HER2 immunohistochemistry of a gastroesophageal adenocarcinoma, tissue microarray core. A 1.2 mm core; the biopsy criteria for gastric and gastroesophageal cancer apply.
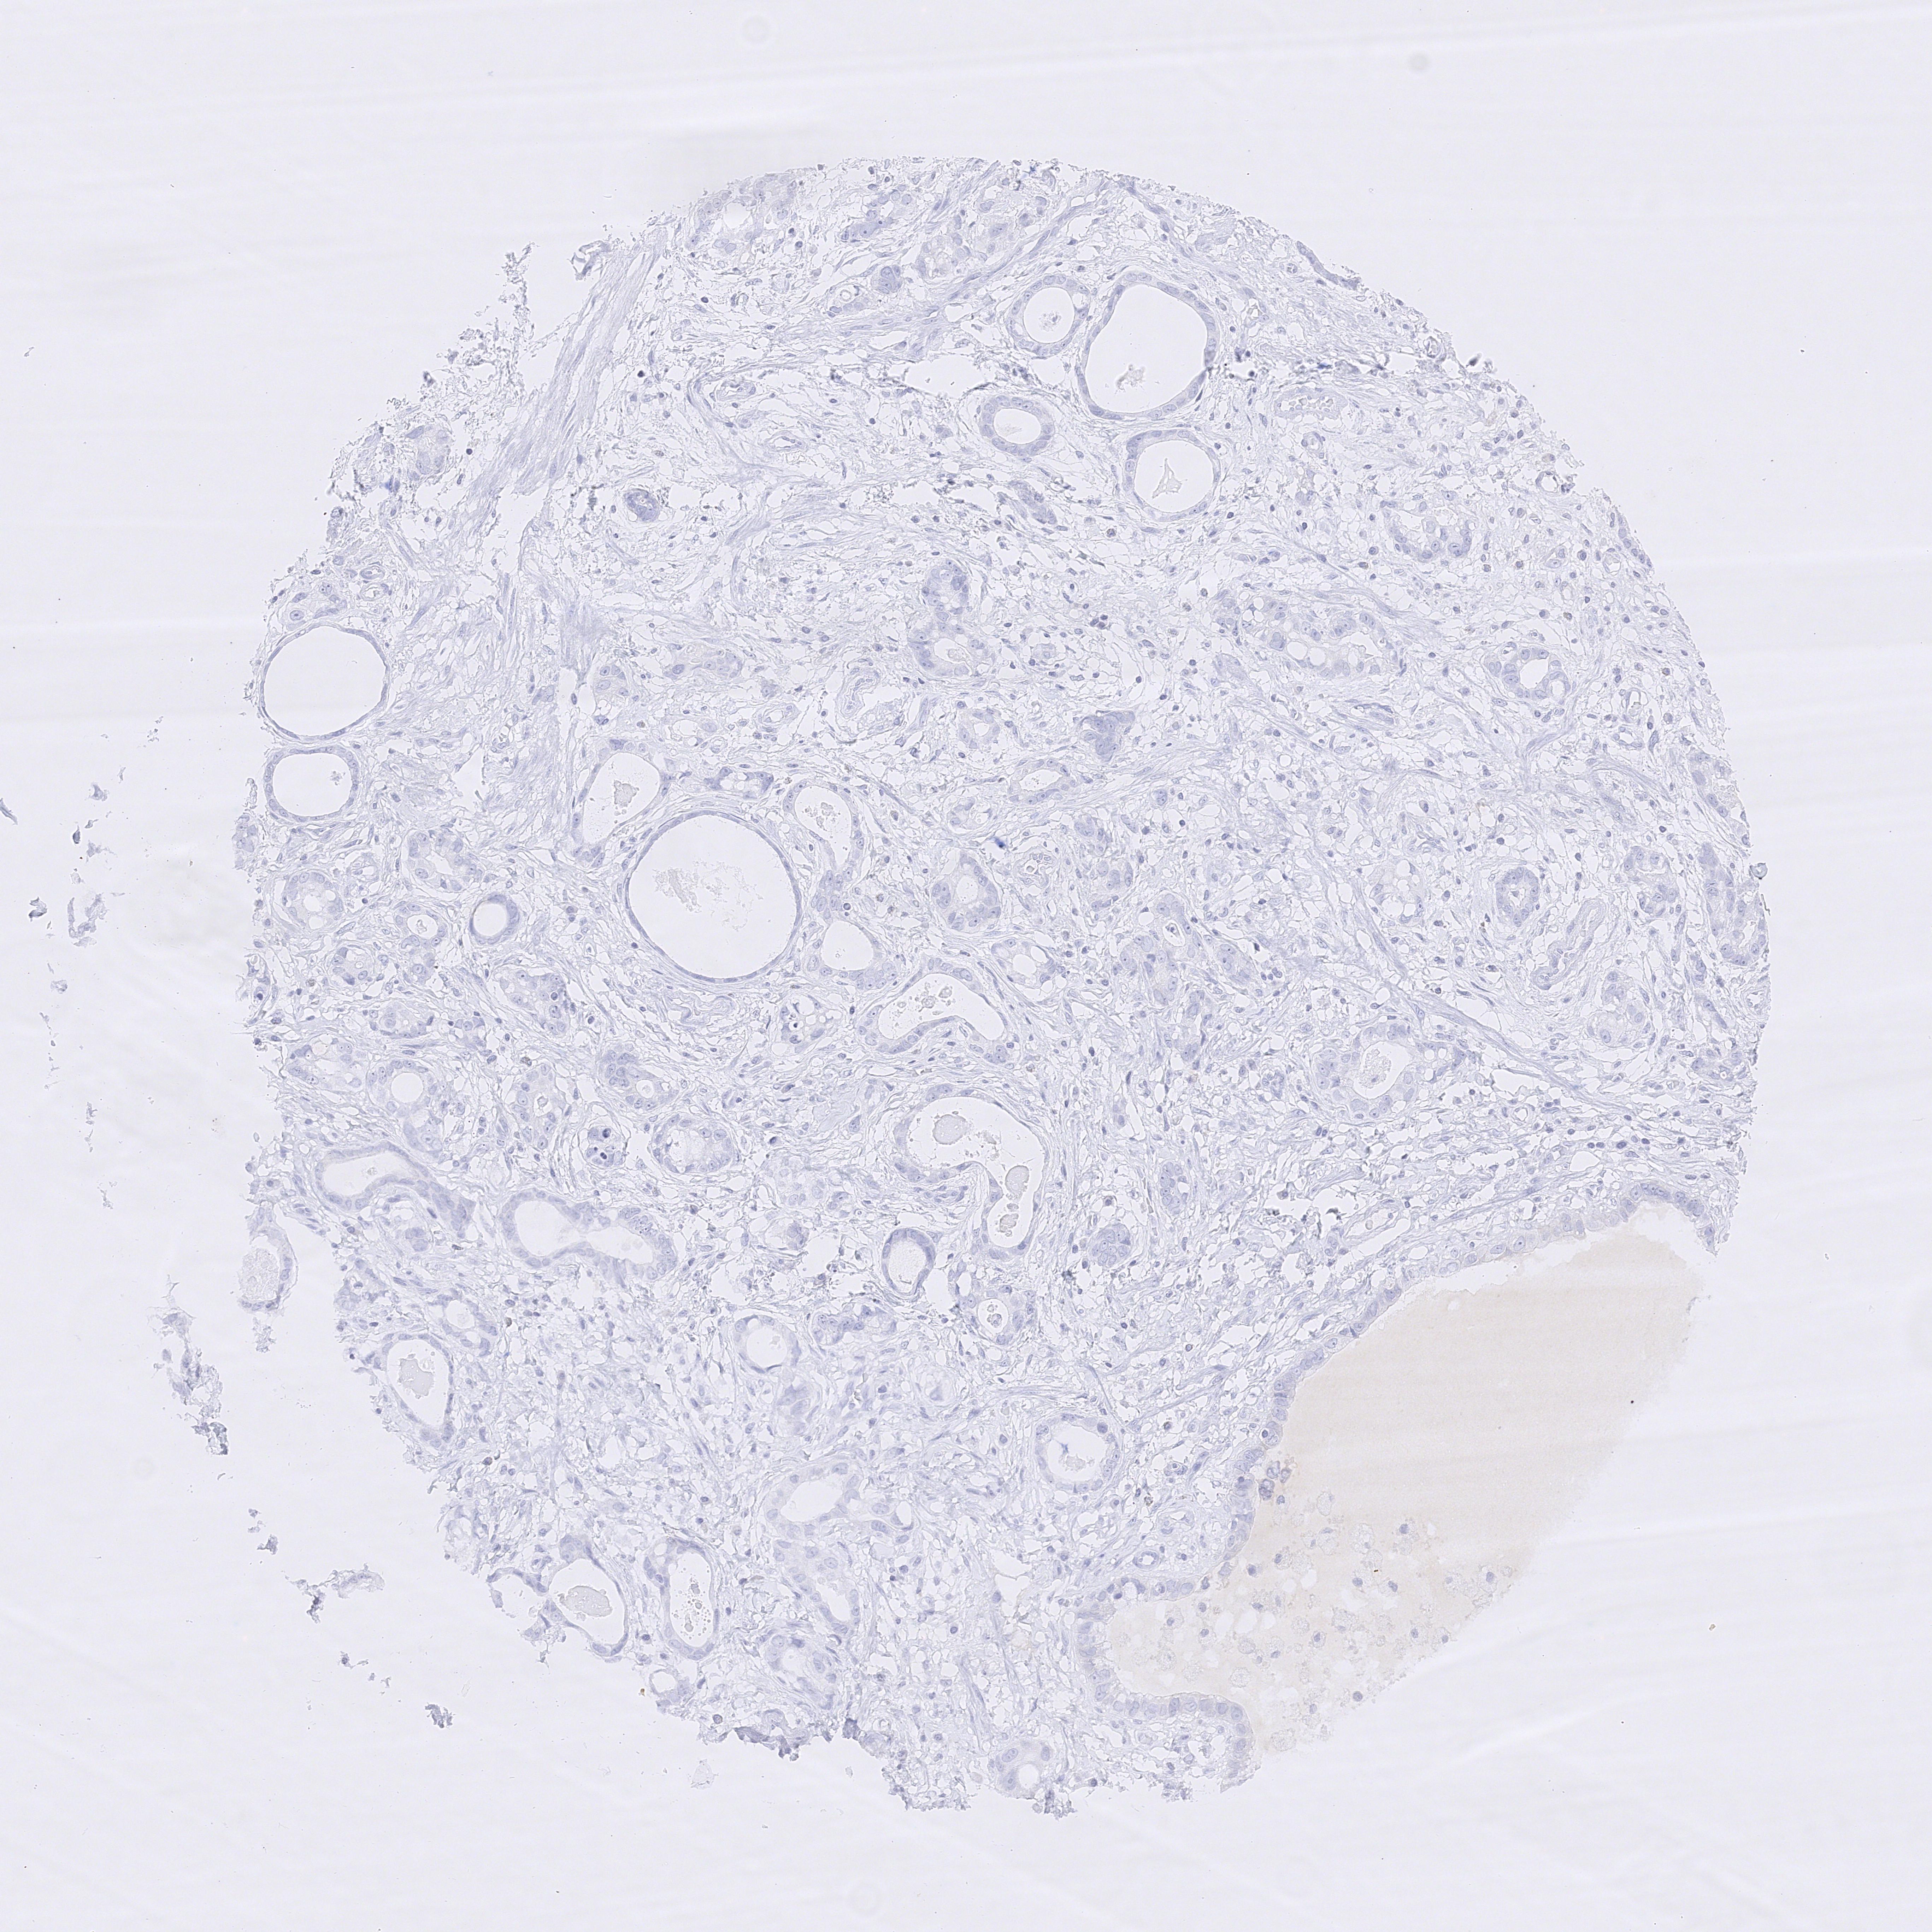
HER2 IHC score: 0 (negative).